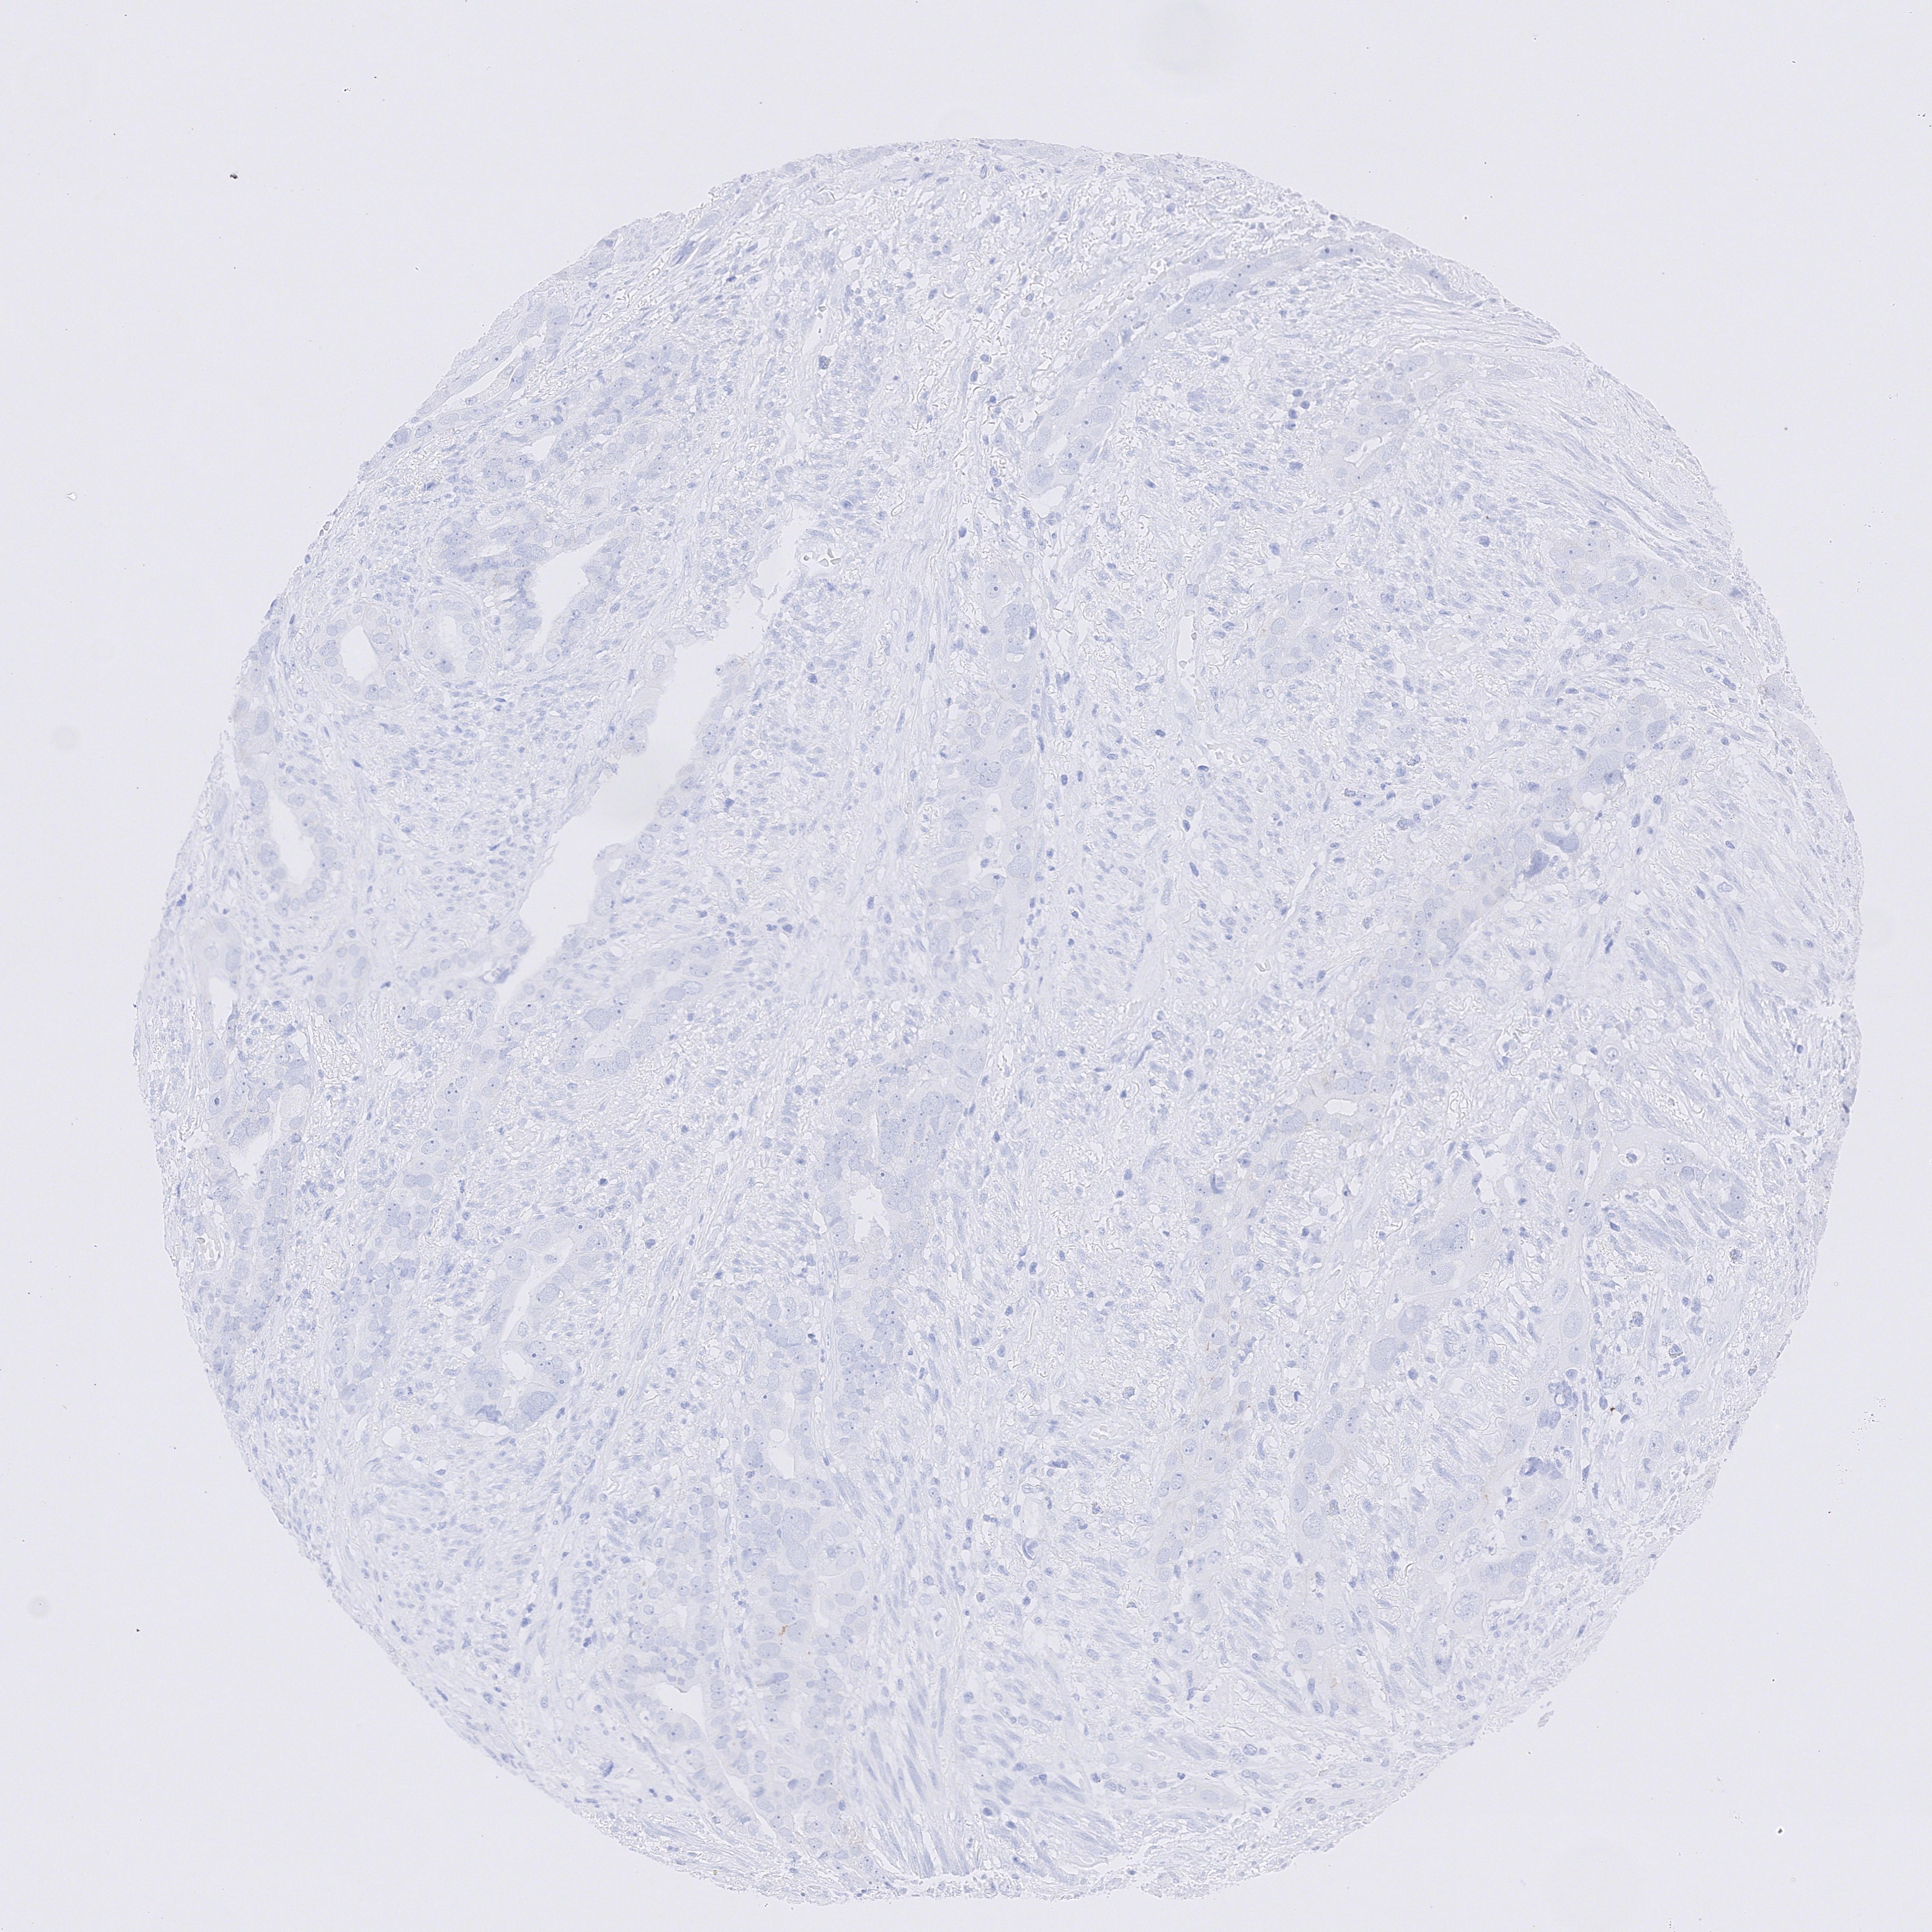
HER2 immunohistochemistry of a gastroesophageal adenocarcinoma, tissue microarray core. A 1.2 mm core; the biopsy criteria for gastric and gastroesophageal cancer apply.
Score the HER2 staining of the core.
HER2 IHC score: 0 (negative).